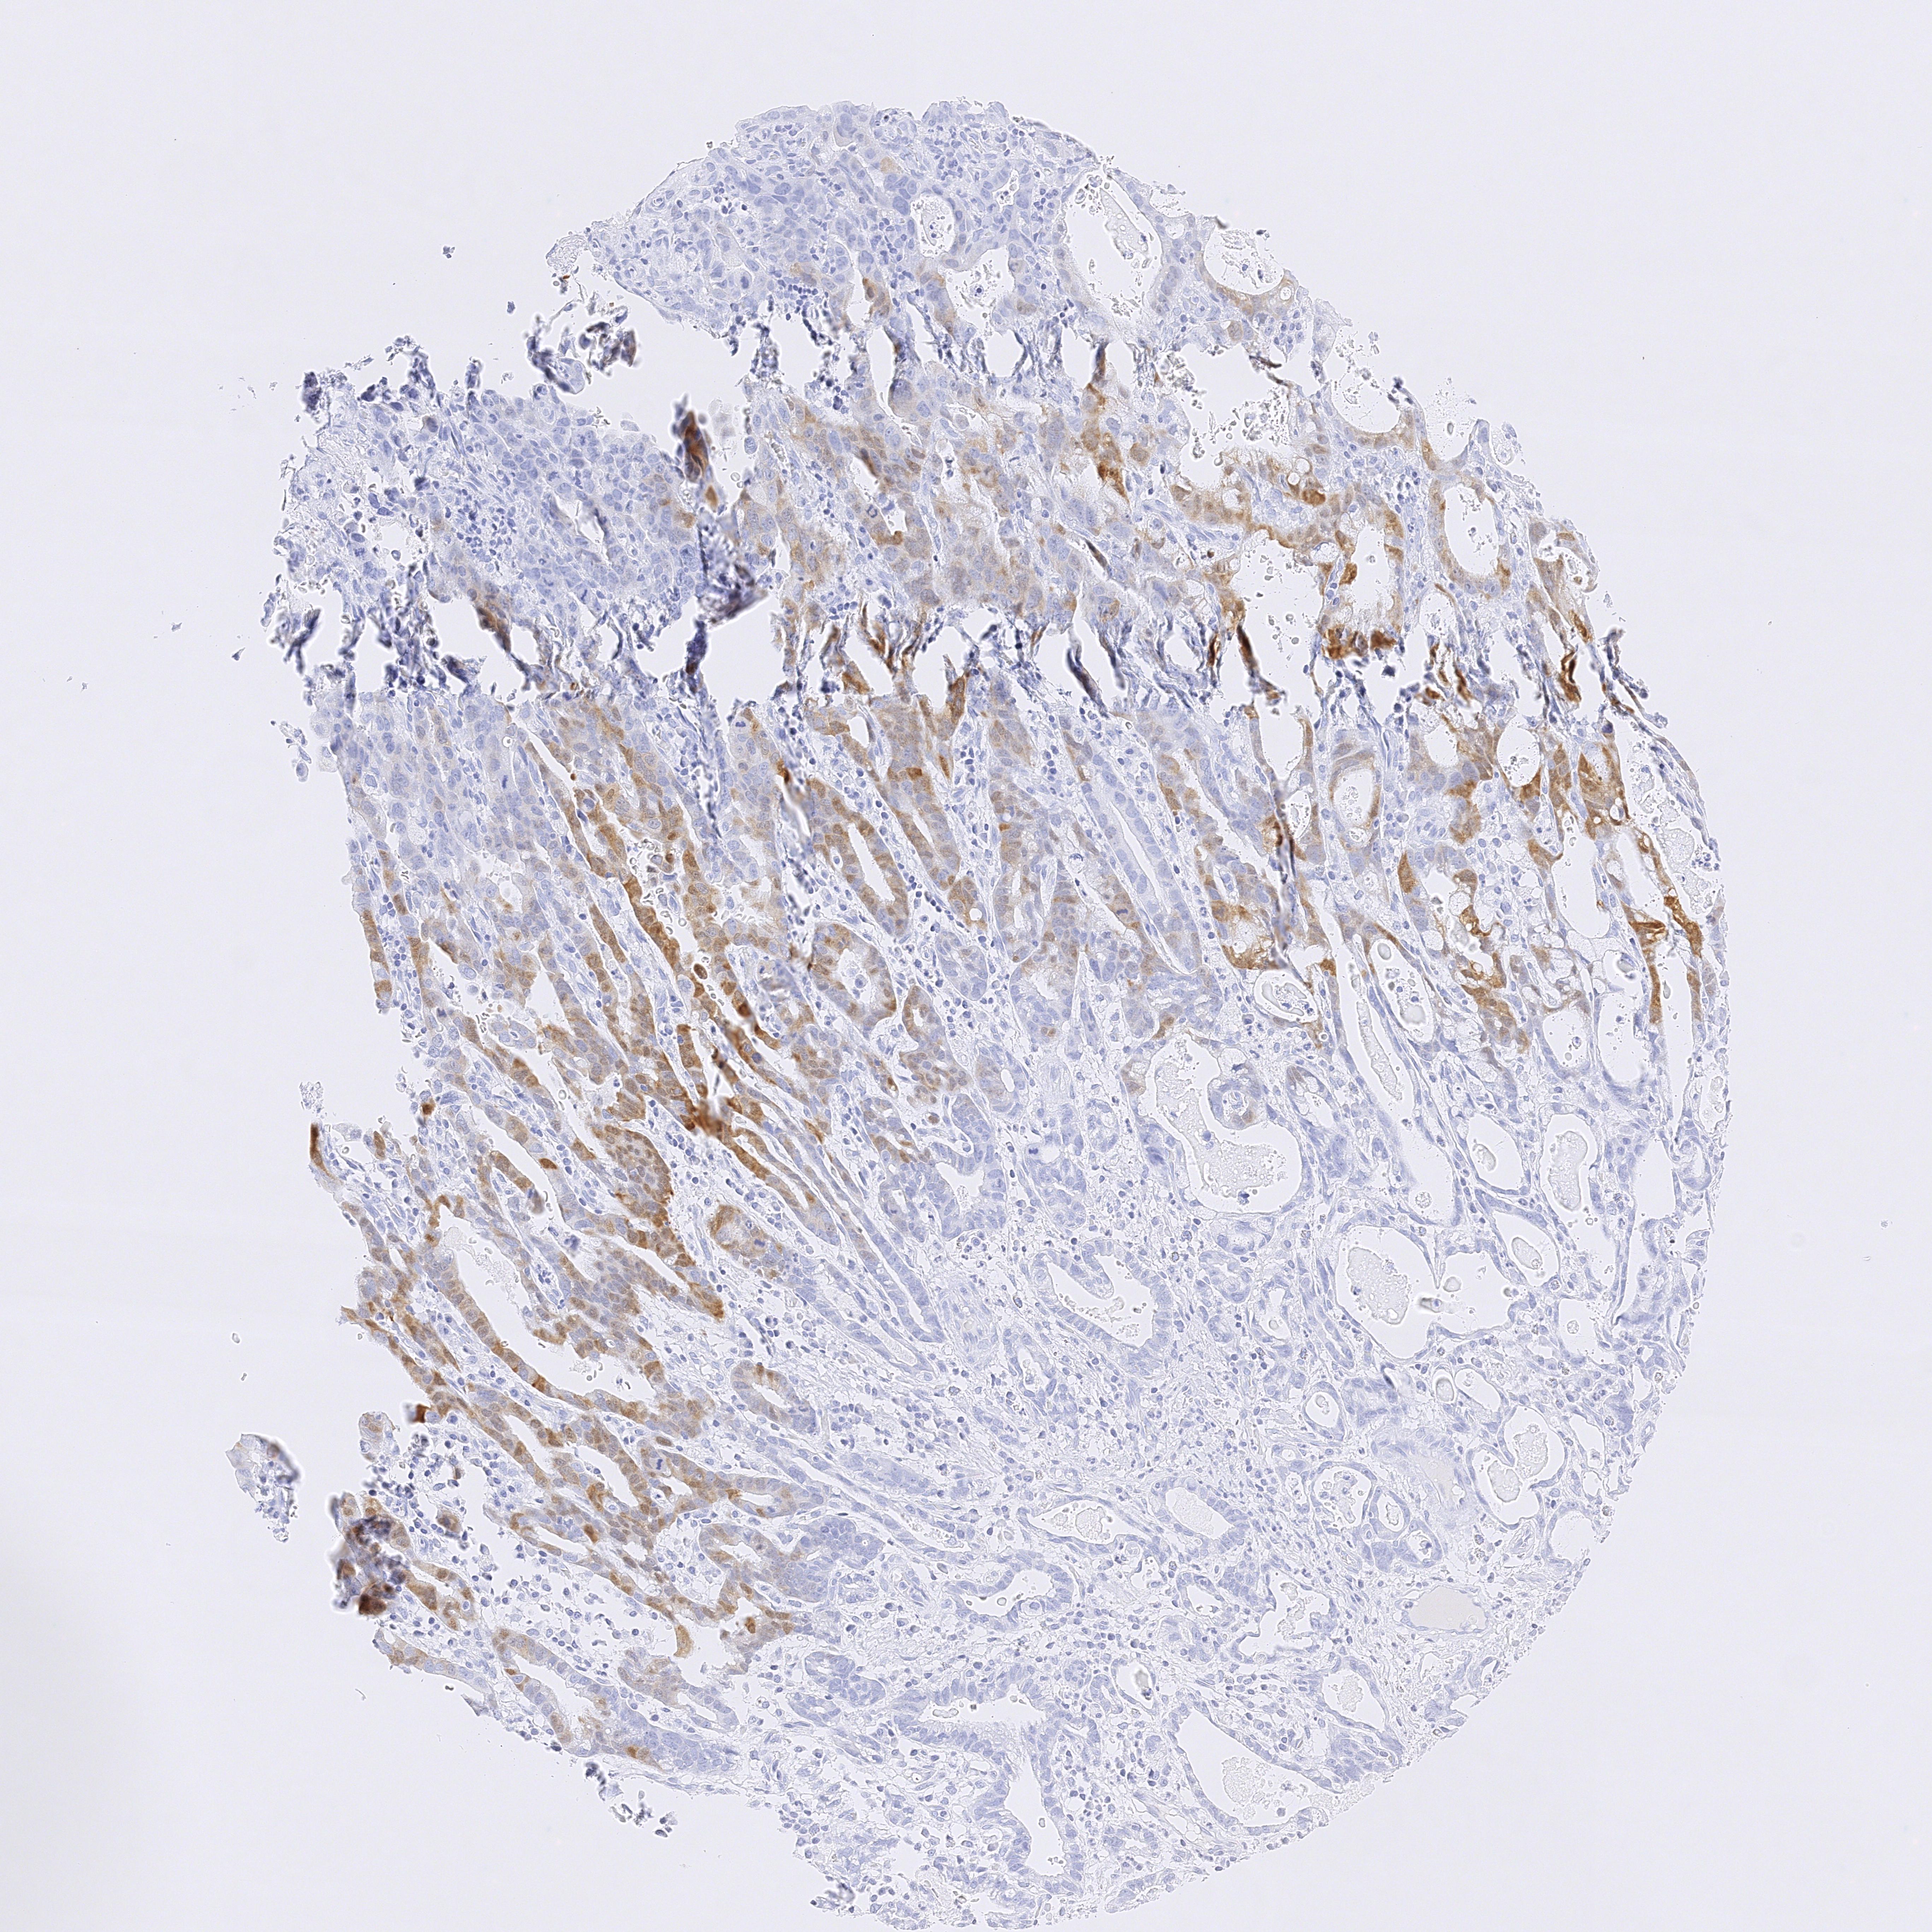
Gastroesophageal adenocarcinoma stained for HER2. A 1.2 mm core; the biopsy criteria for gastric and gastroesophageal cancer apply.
{"her2_score": "2+", "interpretation": "equivocal"}
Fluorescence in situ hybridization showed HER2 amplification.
IHC 2+ with this result gives a final HER2 status of positive.